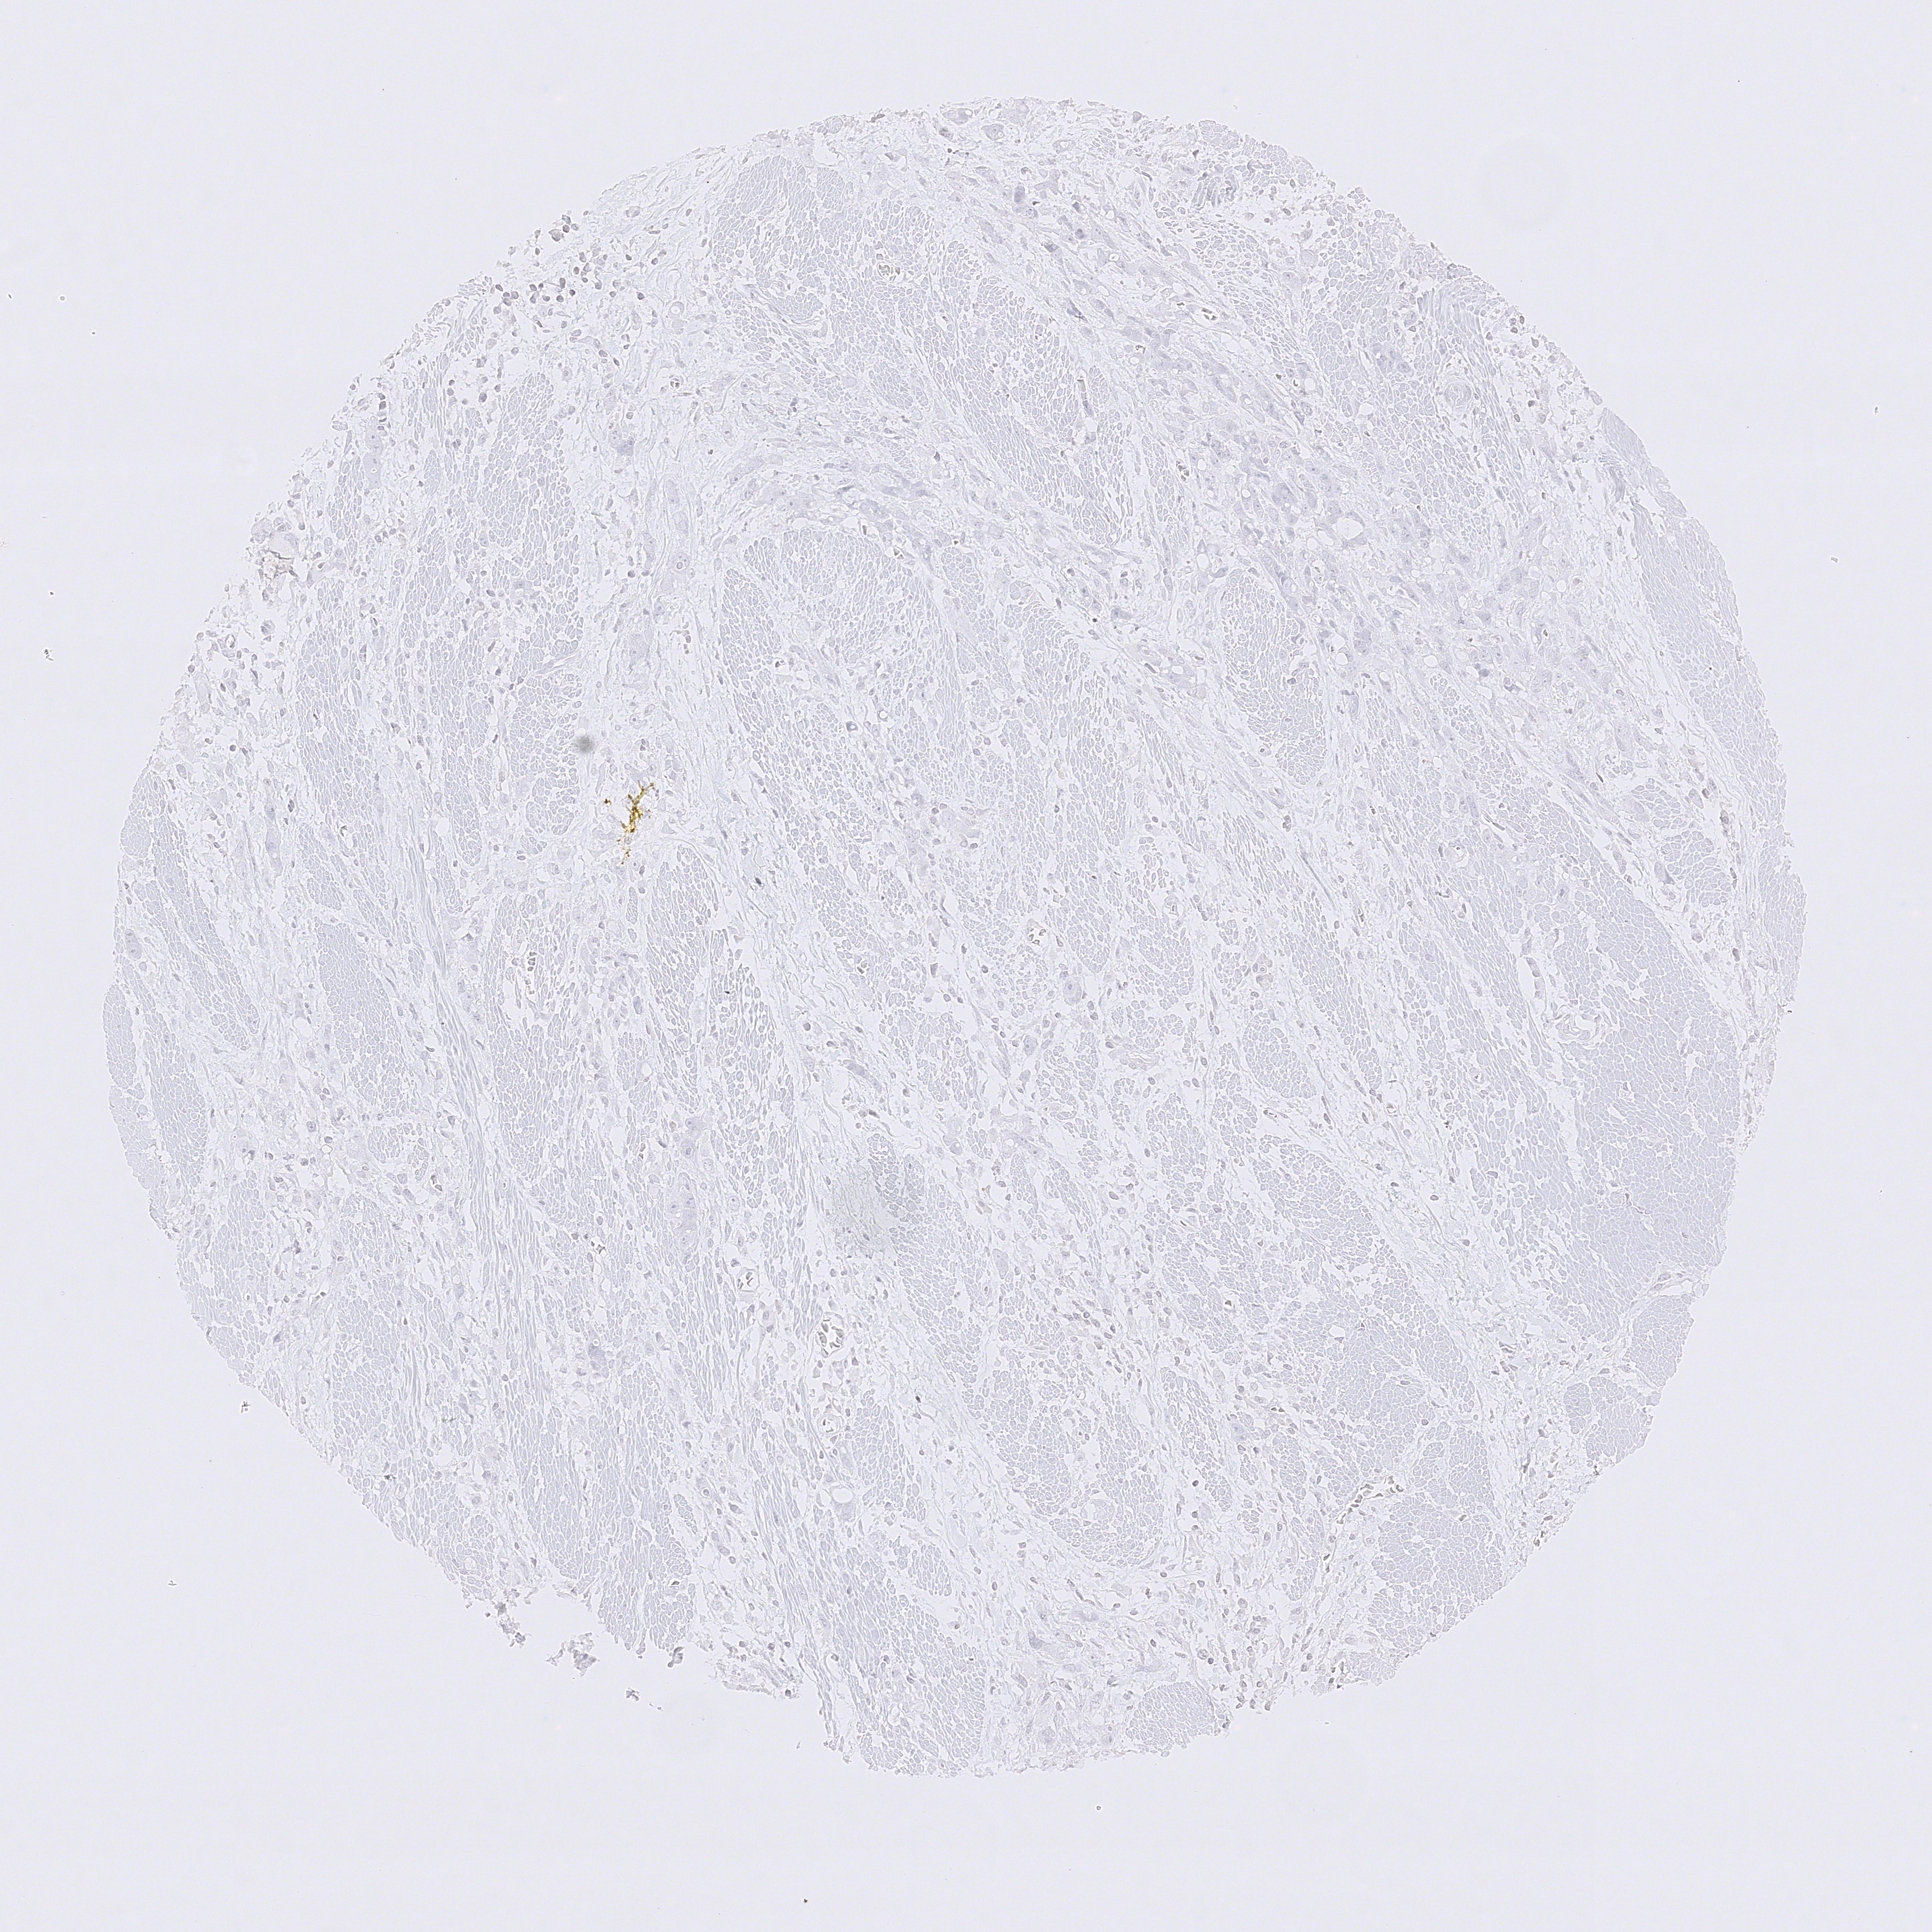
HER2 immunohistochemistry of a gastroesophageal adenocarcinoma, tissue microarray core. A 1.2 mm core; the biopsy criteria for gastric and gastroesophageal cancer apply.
{"her2_ihc_score": "0", "interpretation": "negative"}